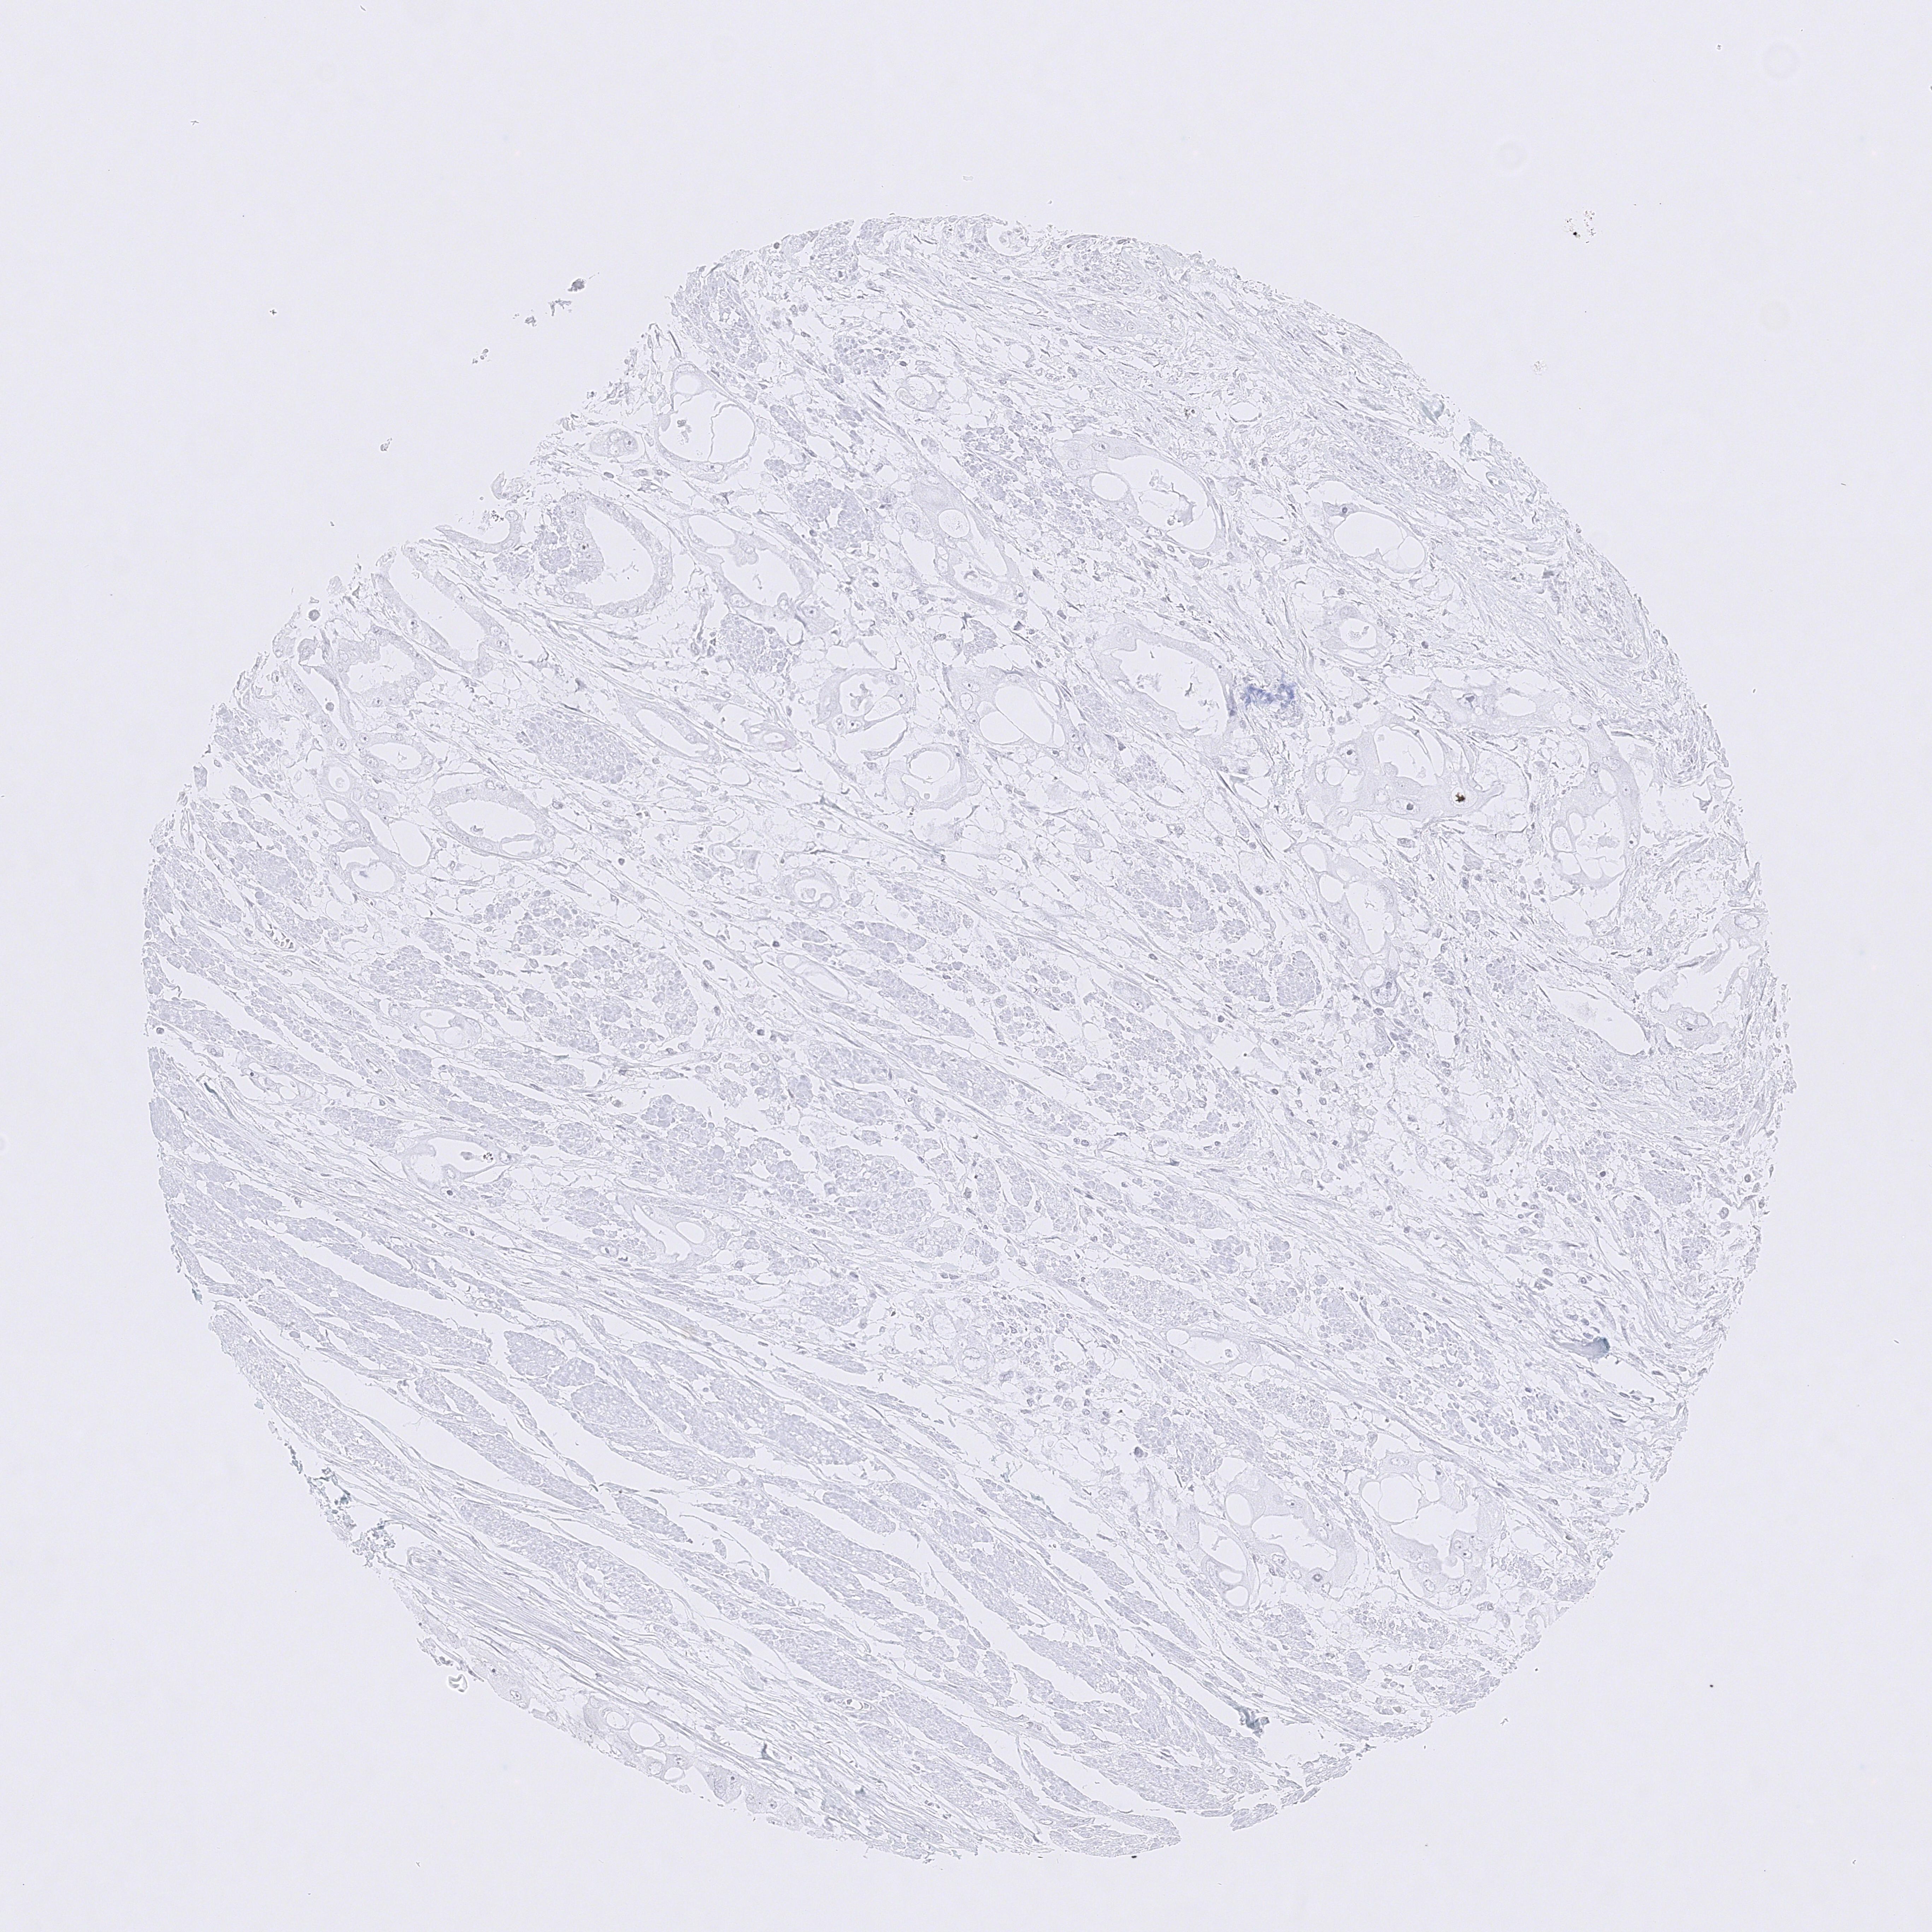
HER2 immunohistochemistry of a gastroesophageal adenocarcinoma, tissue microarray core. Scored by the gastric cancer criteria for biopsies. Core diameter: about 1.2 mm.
HER2 IHC score: 0
Interpretation: negative